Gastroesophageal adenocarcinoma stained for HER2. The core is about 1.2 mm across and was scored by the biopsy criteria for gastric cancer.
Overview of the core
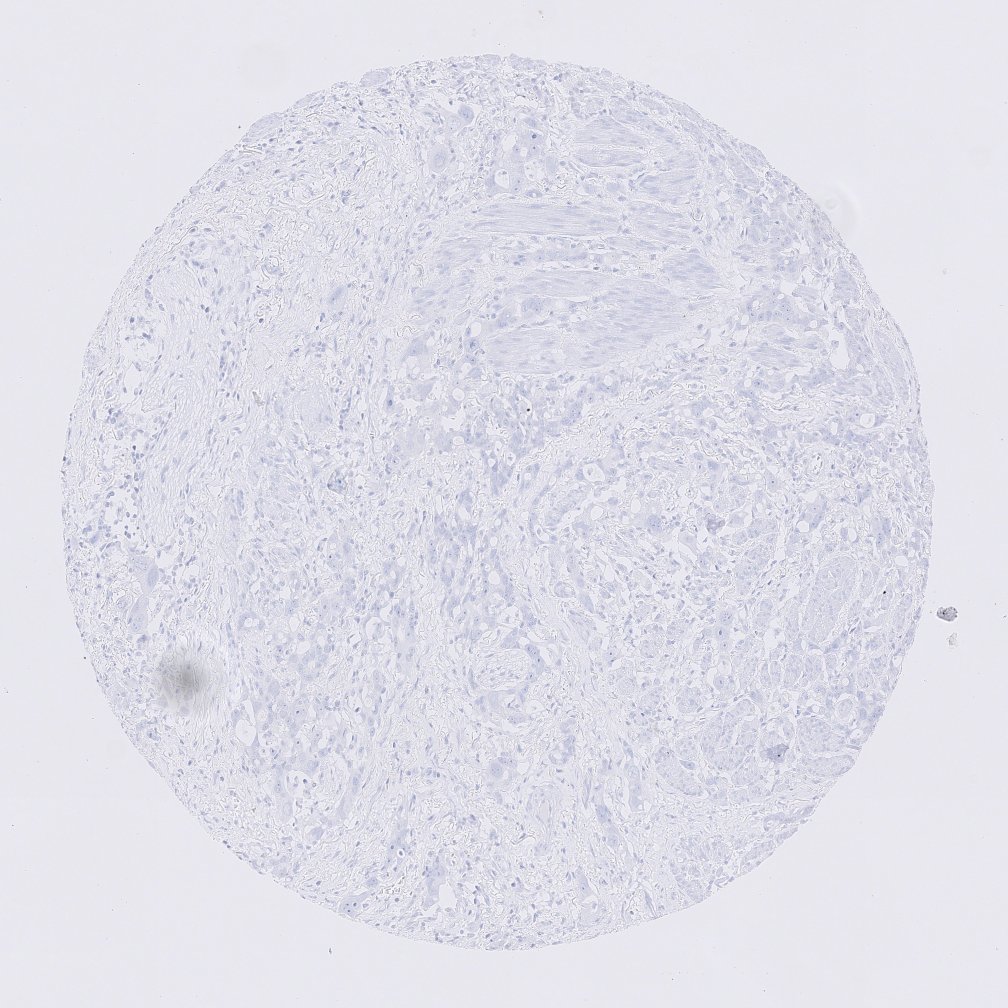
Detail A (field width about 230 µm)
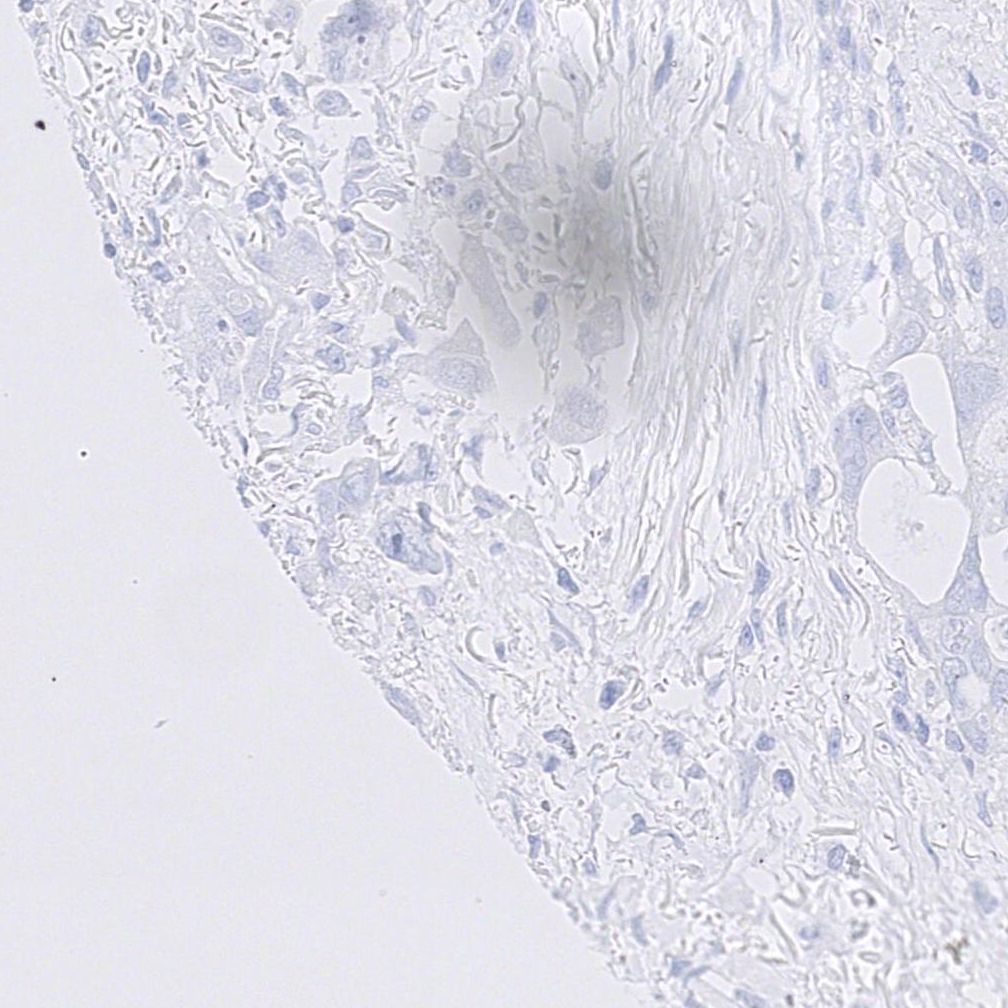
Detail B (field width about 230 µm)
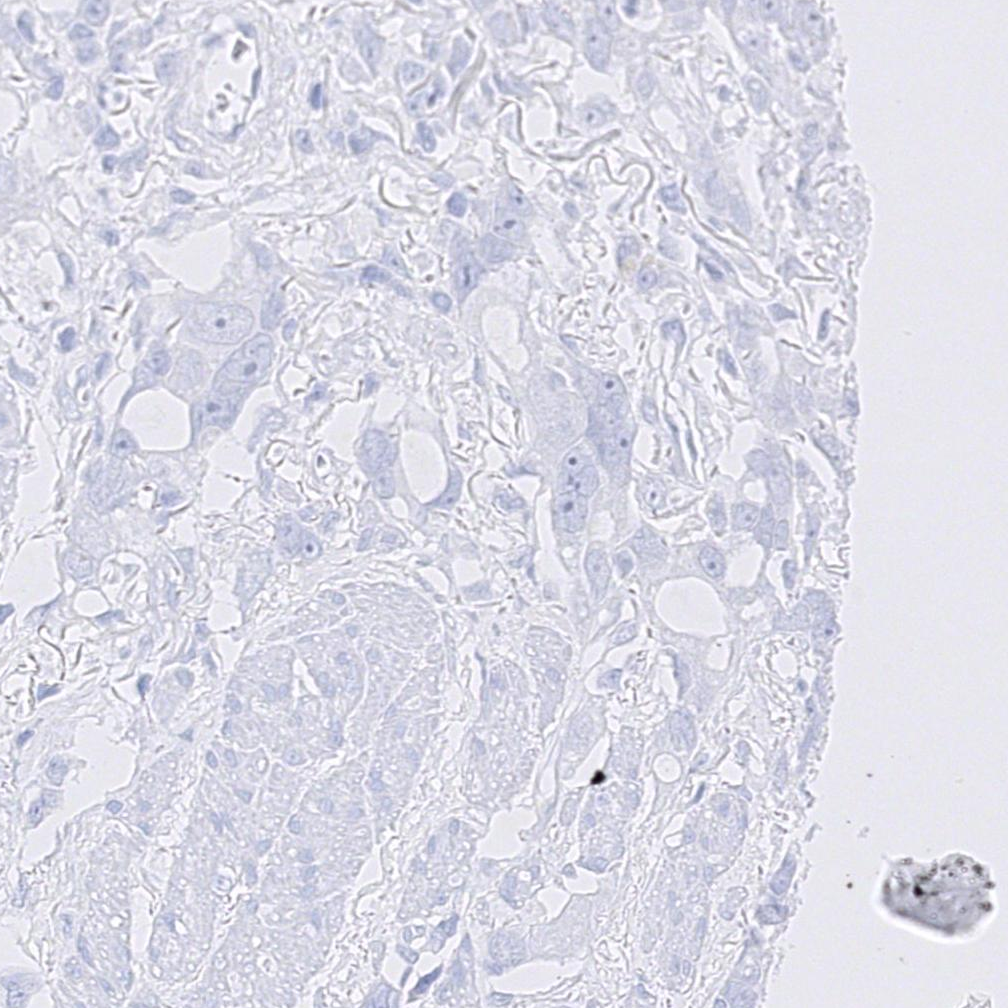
IHC score: 0
Interpretation: negative